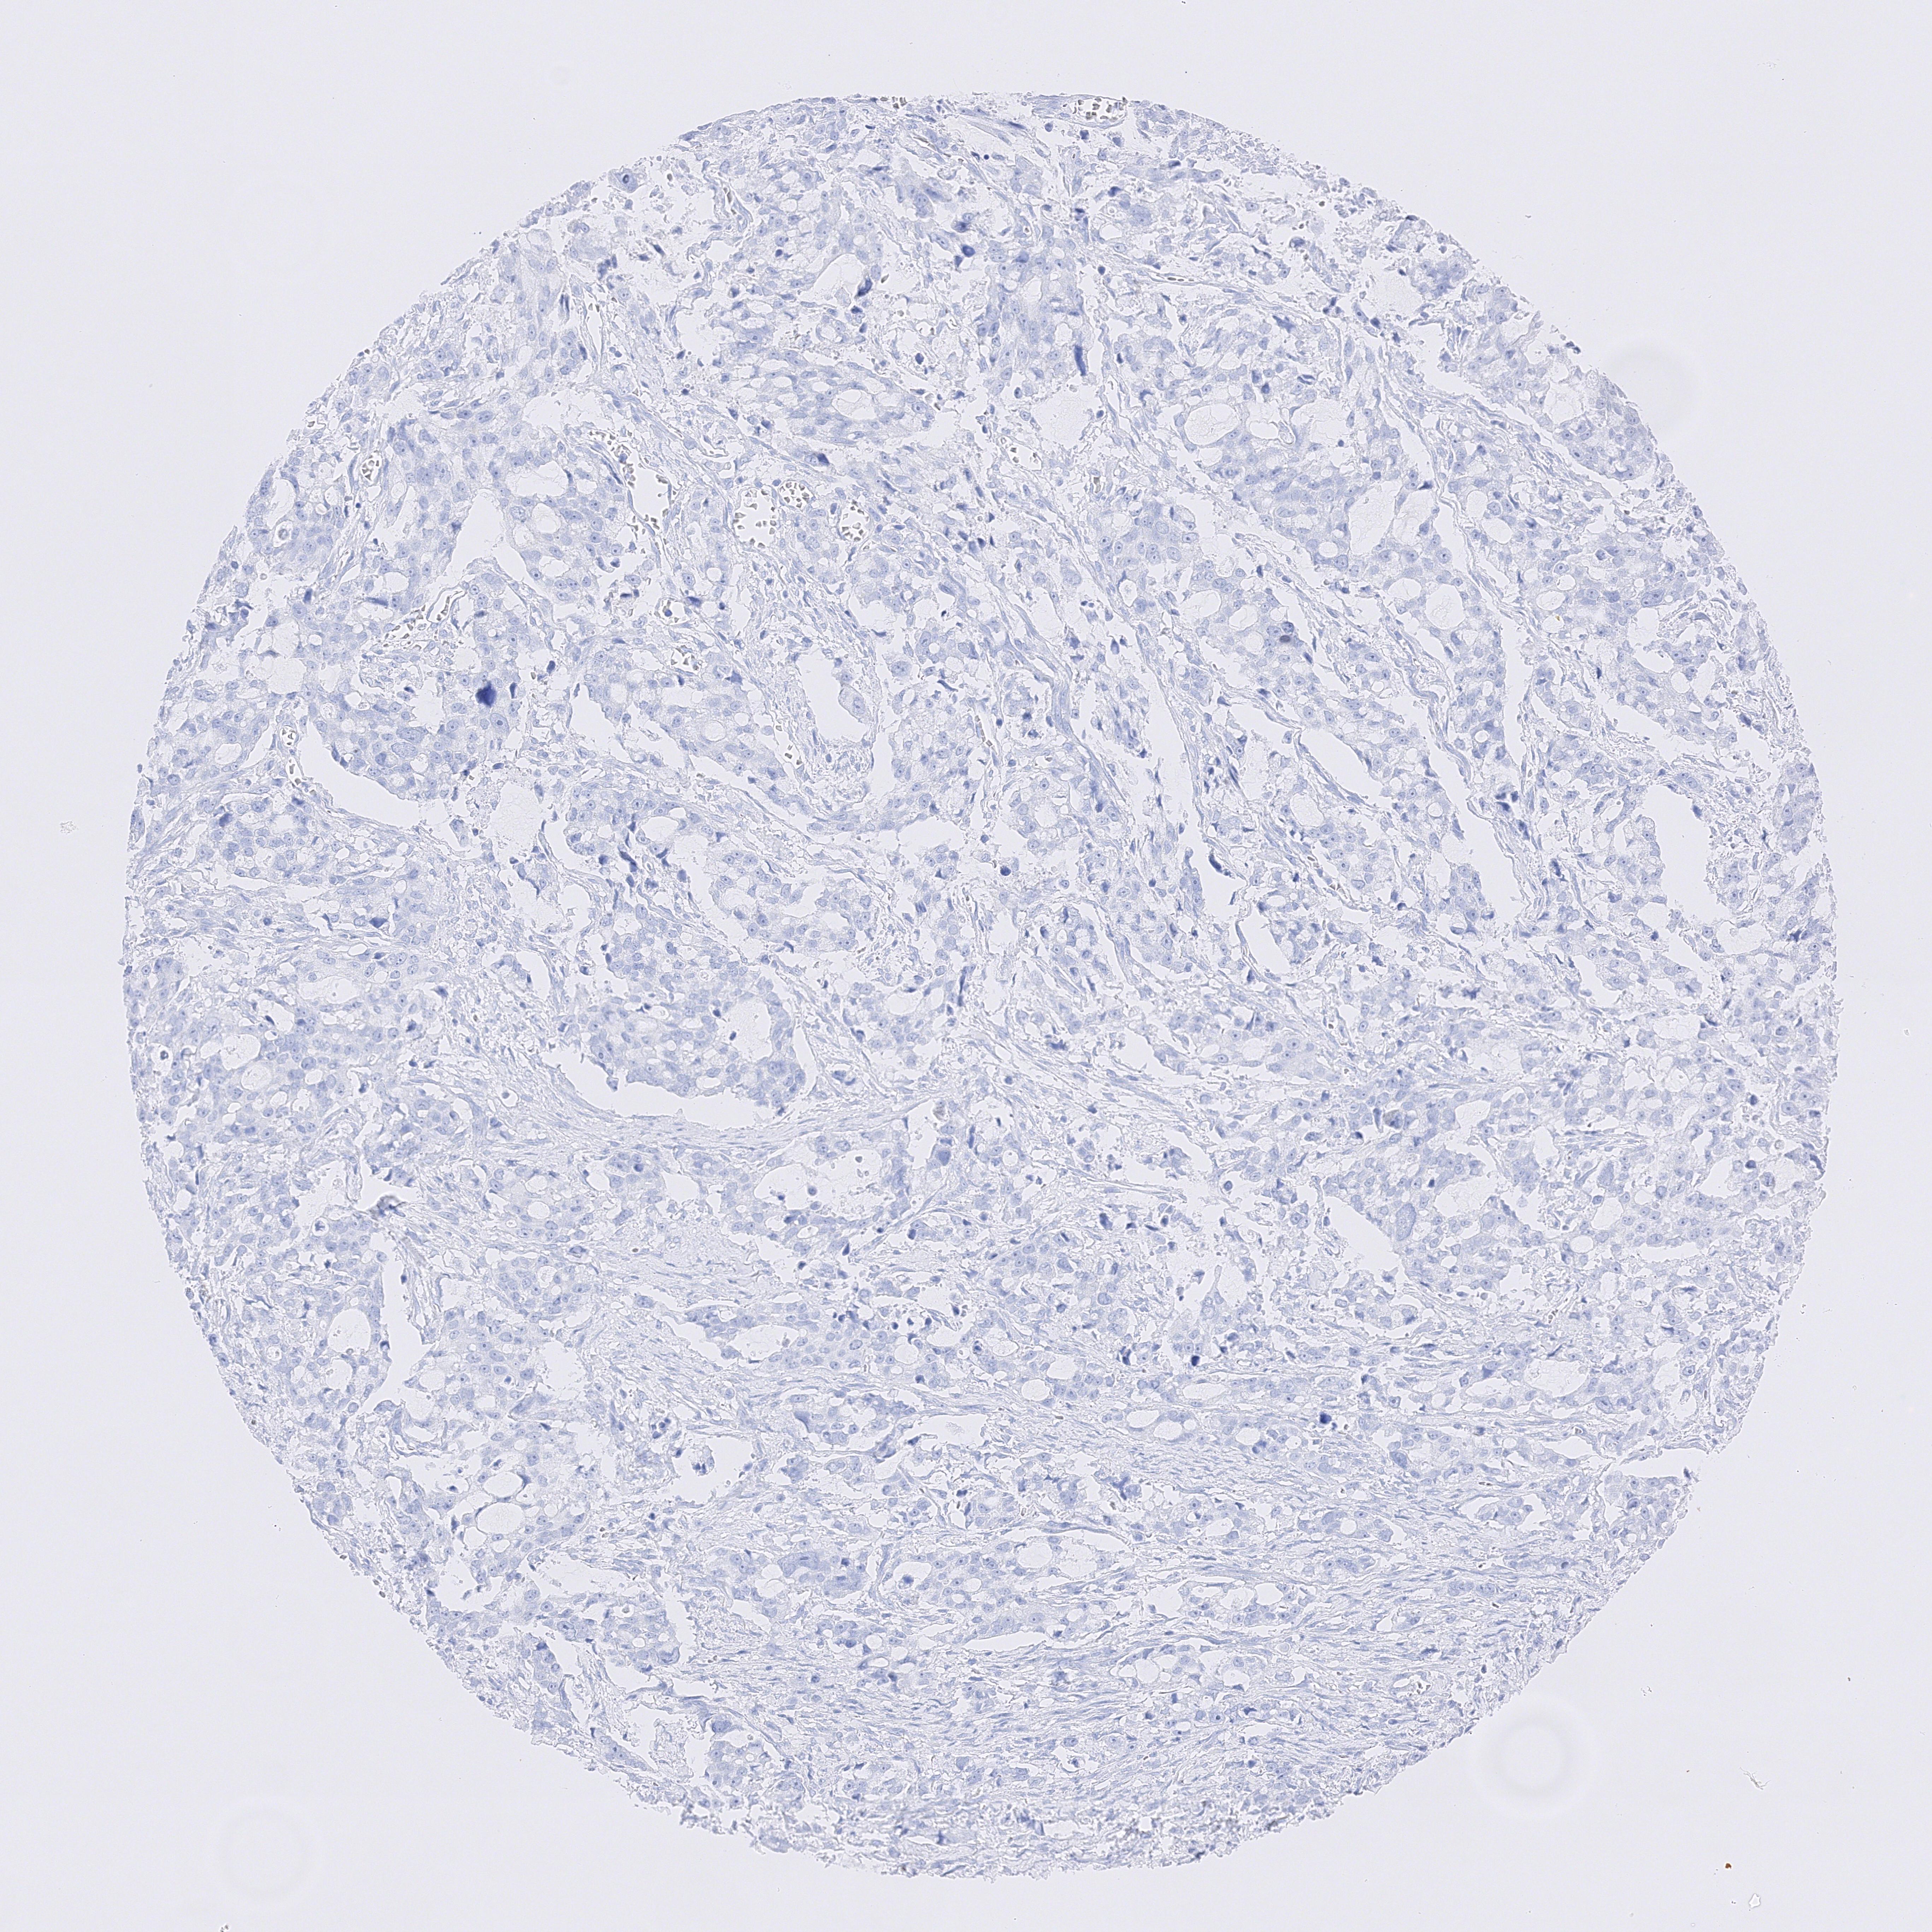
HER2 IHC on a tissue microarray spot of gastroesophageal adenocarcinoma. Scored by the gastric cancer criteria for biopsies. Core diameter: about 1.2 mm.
{"her2_ihc_score": "0", "interpretation": "negative"}